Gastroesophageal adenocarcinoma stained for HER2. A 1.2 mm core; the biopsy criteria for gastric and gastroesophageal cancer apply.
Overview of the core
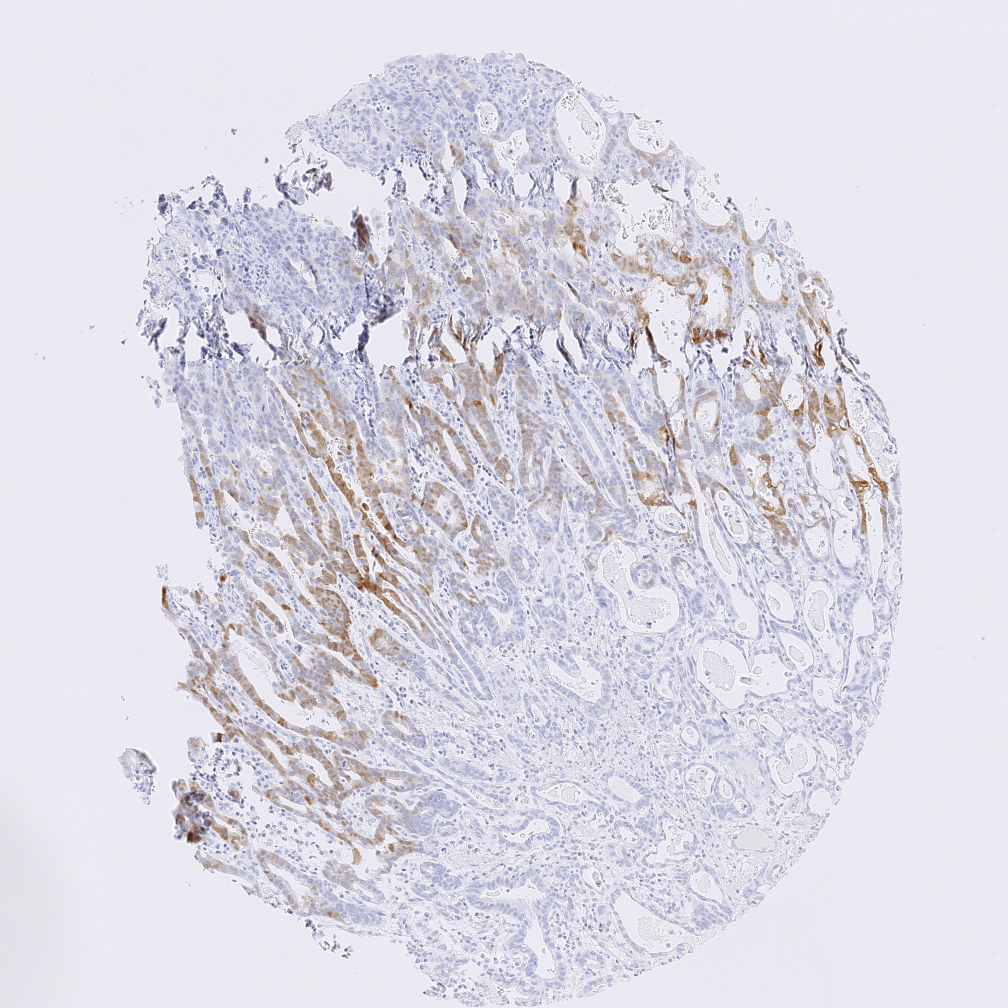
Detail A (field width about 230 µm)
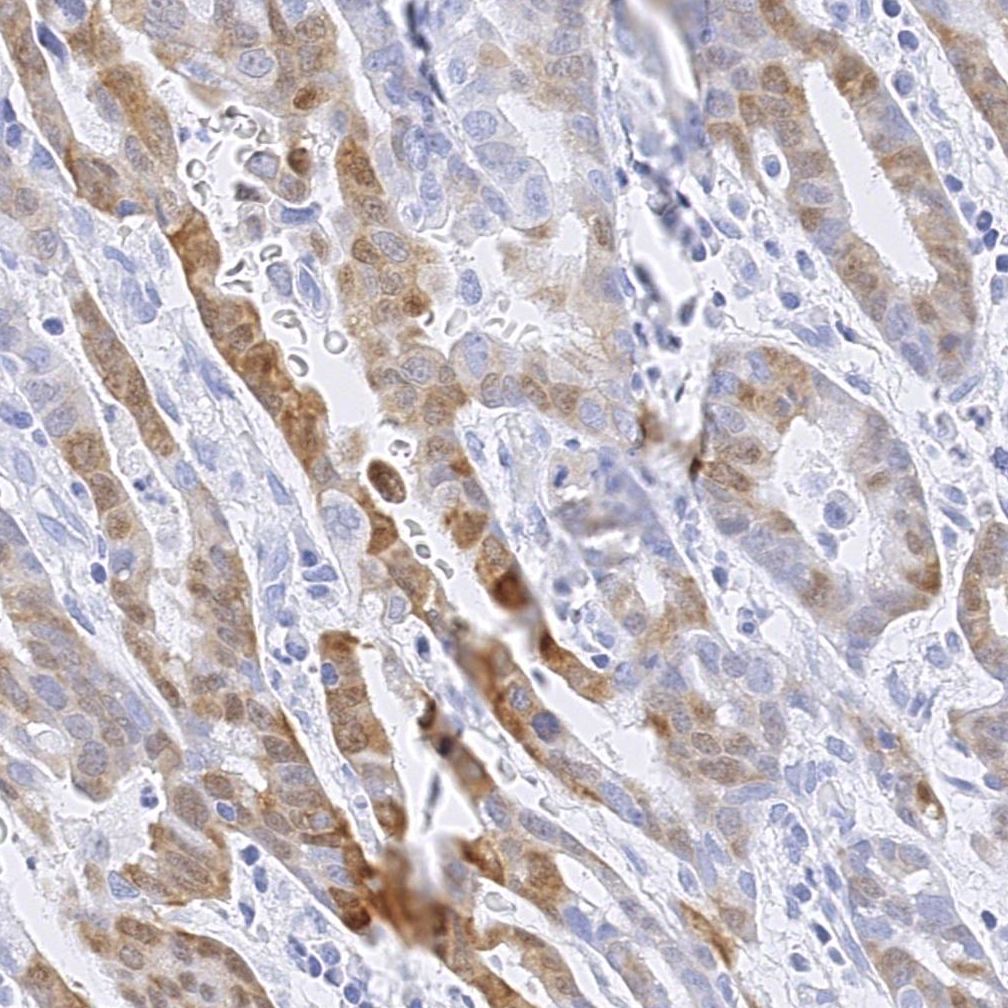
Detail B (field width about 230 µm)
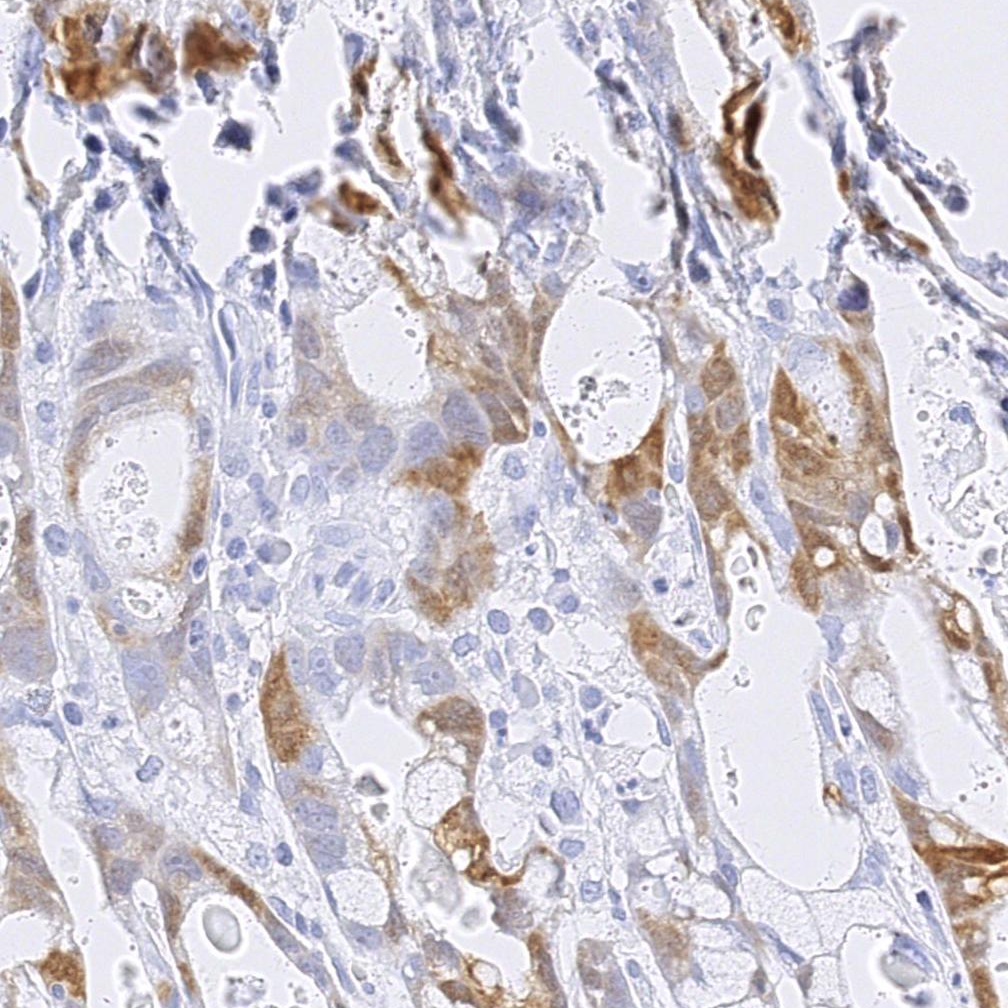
Equivocal for HER2 by immunohistochemistry (score 2+).
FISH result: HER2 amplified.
IHC 2+ with this result gives a final HER2 status of positive.